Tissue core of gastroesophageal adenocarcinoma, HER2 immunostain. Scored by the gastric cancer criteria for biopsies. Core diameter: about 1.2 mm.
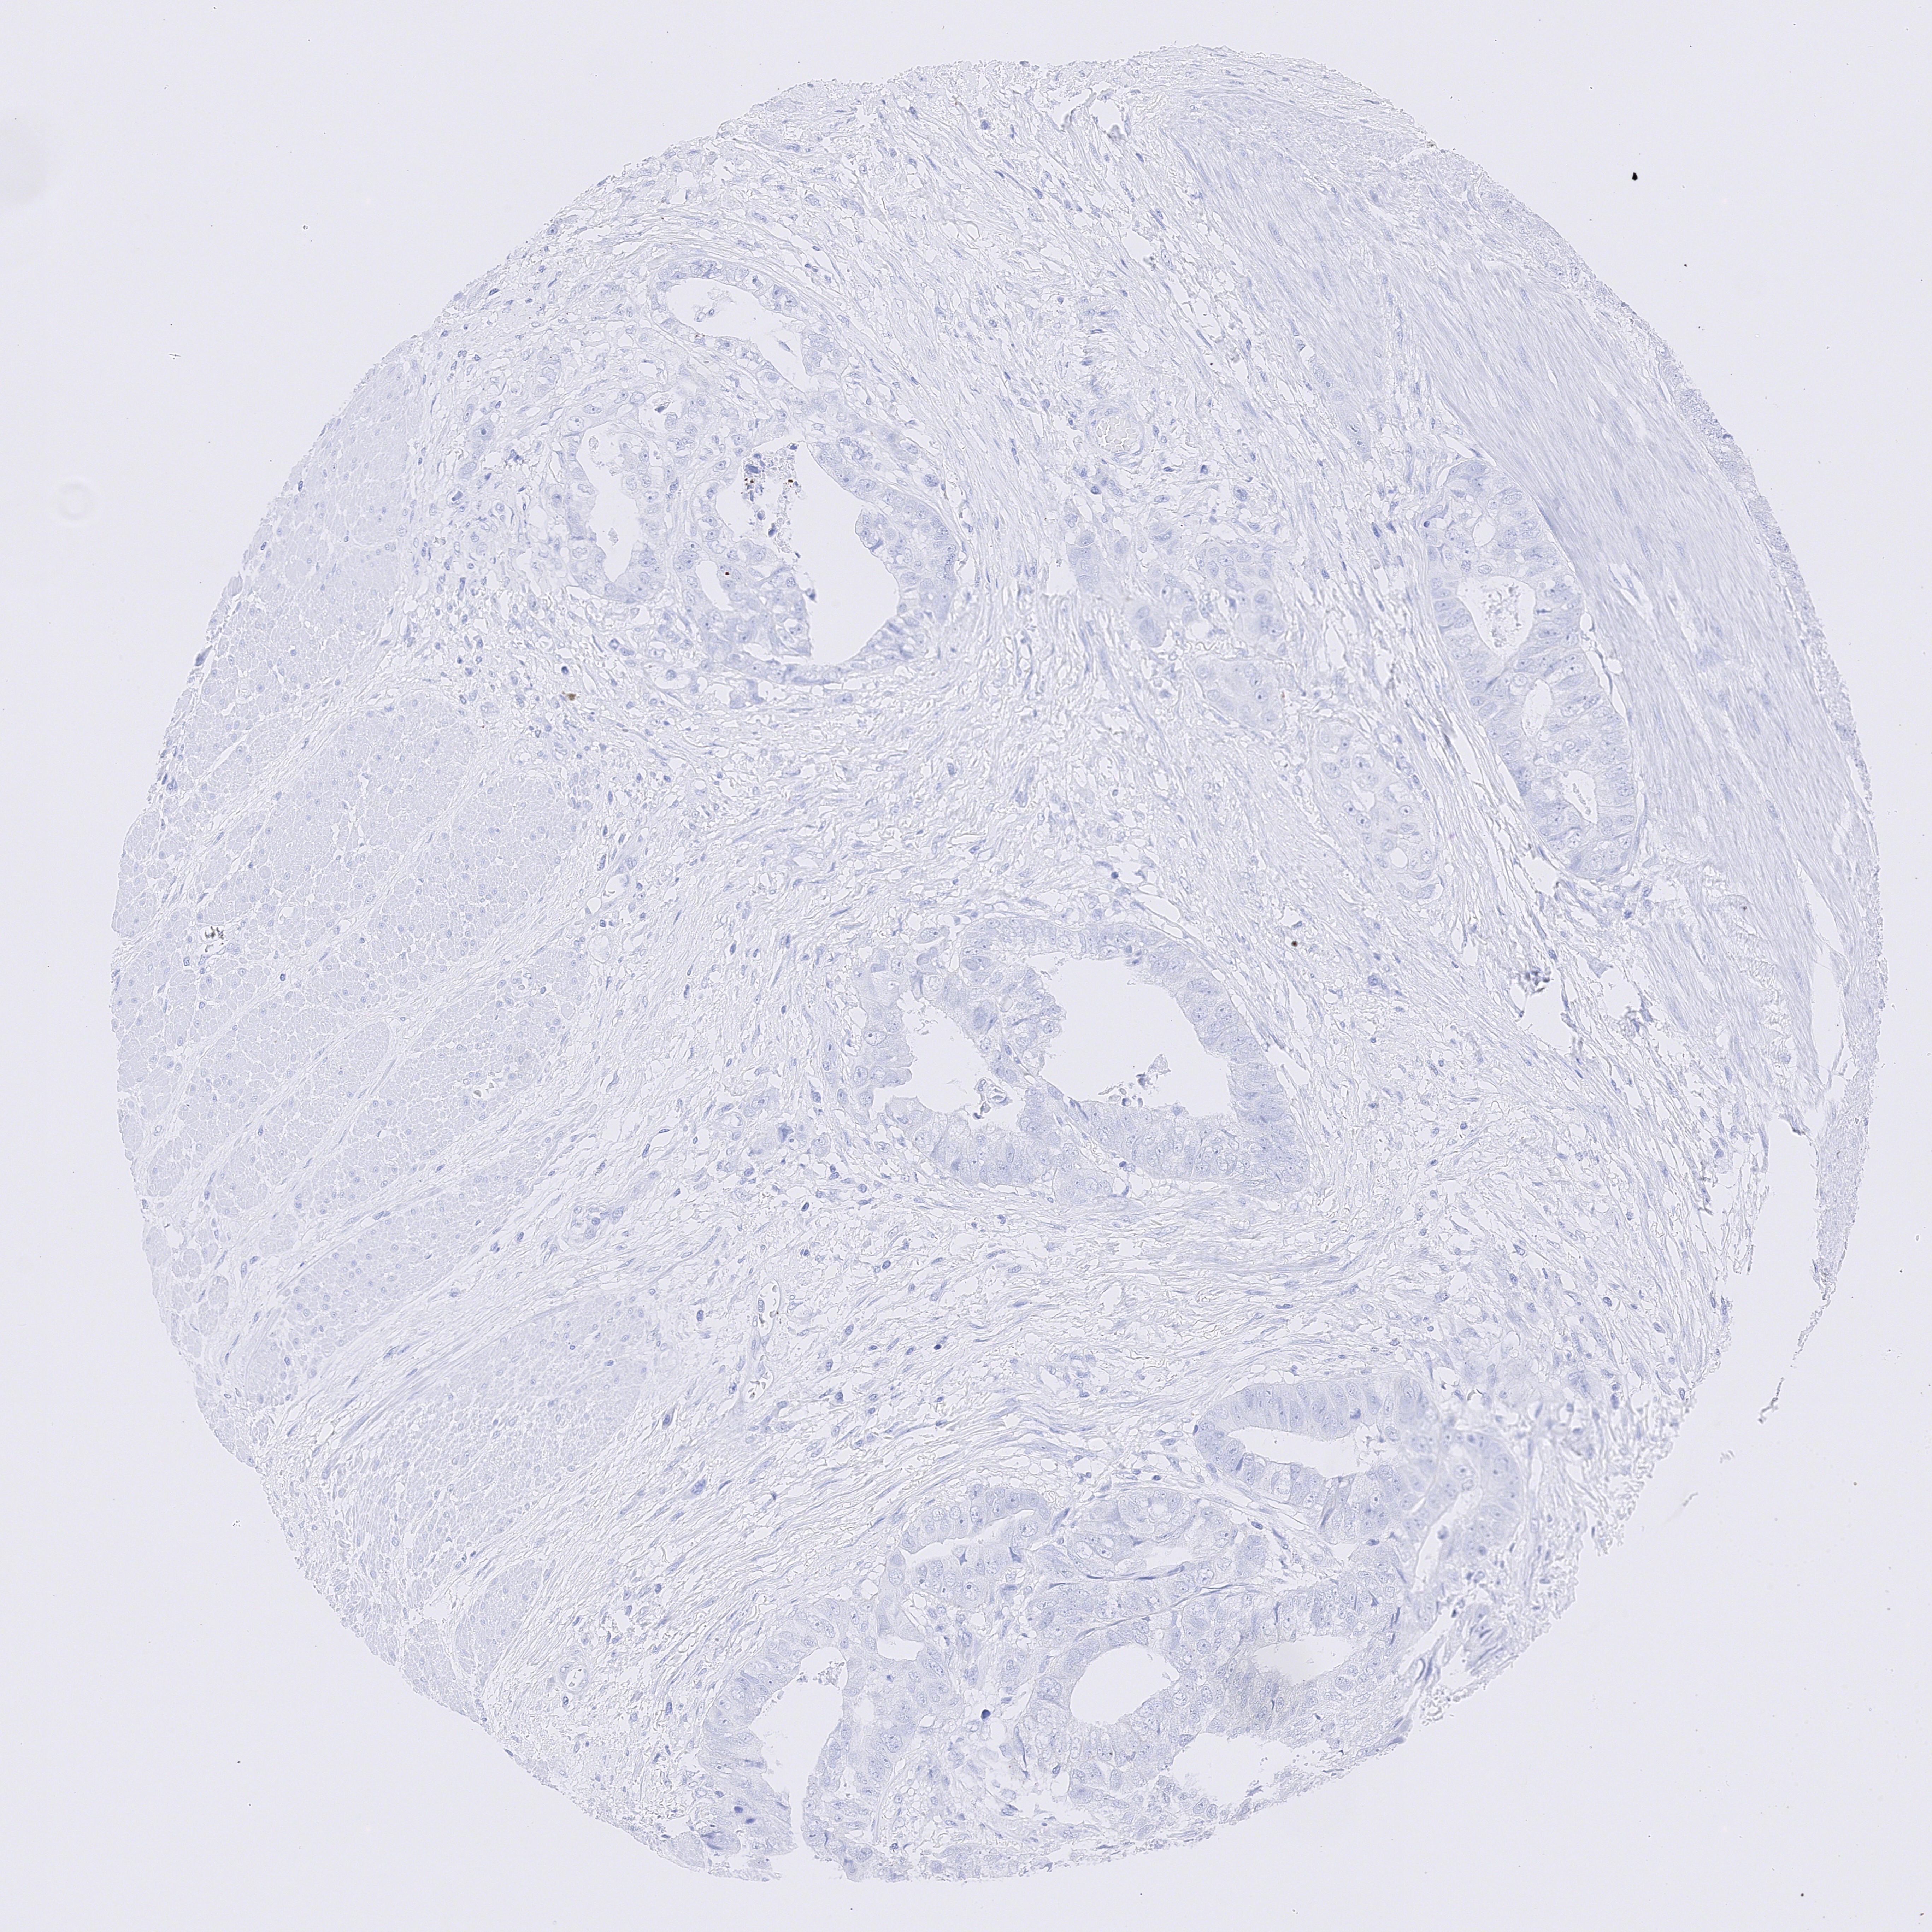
IHC score: 0
Interpretation: negative